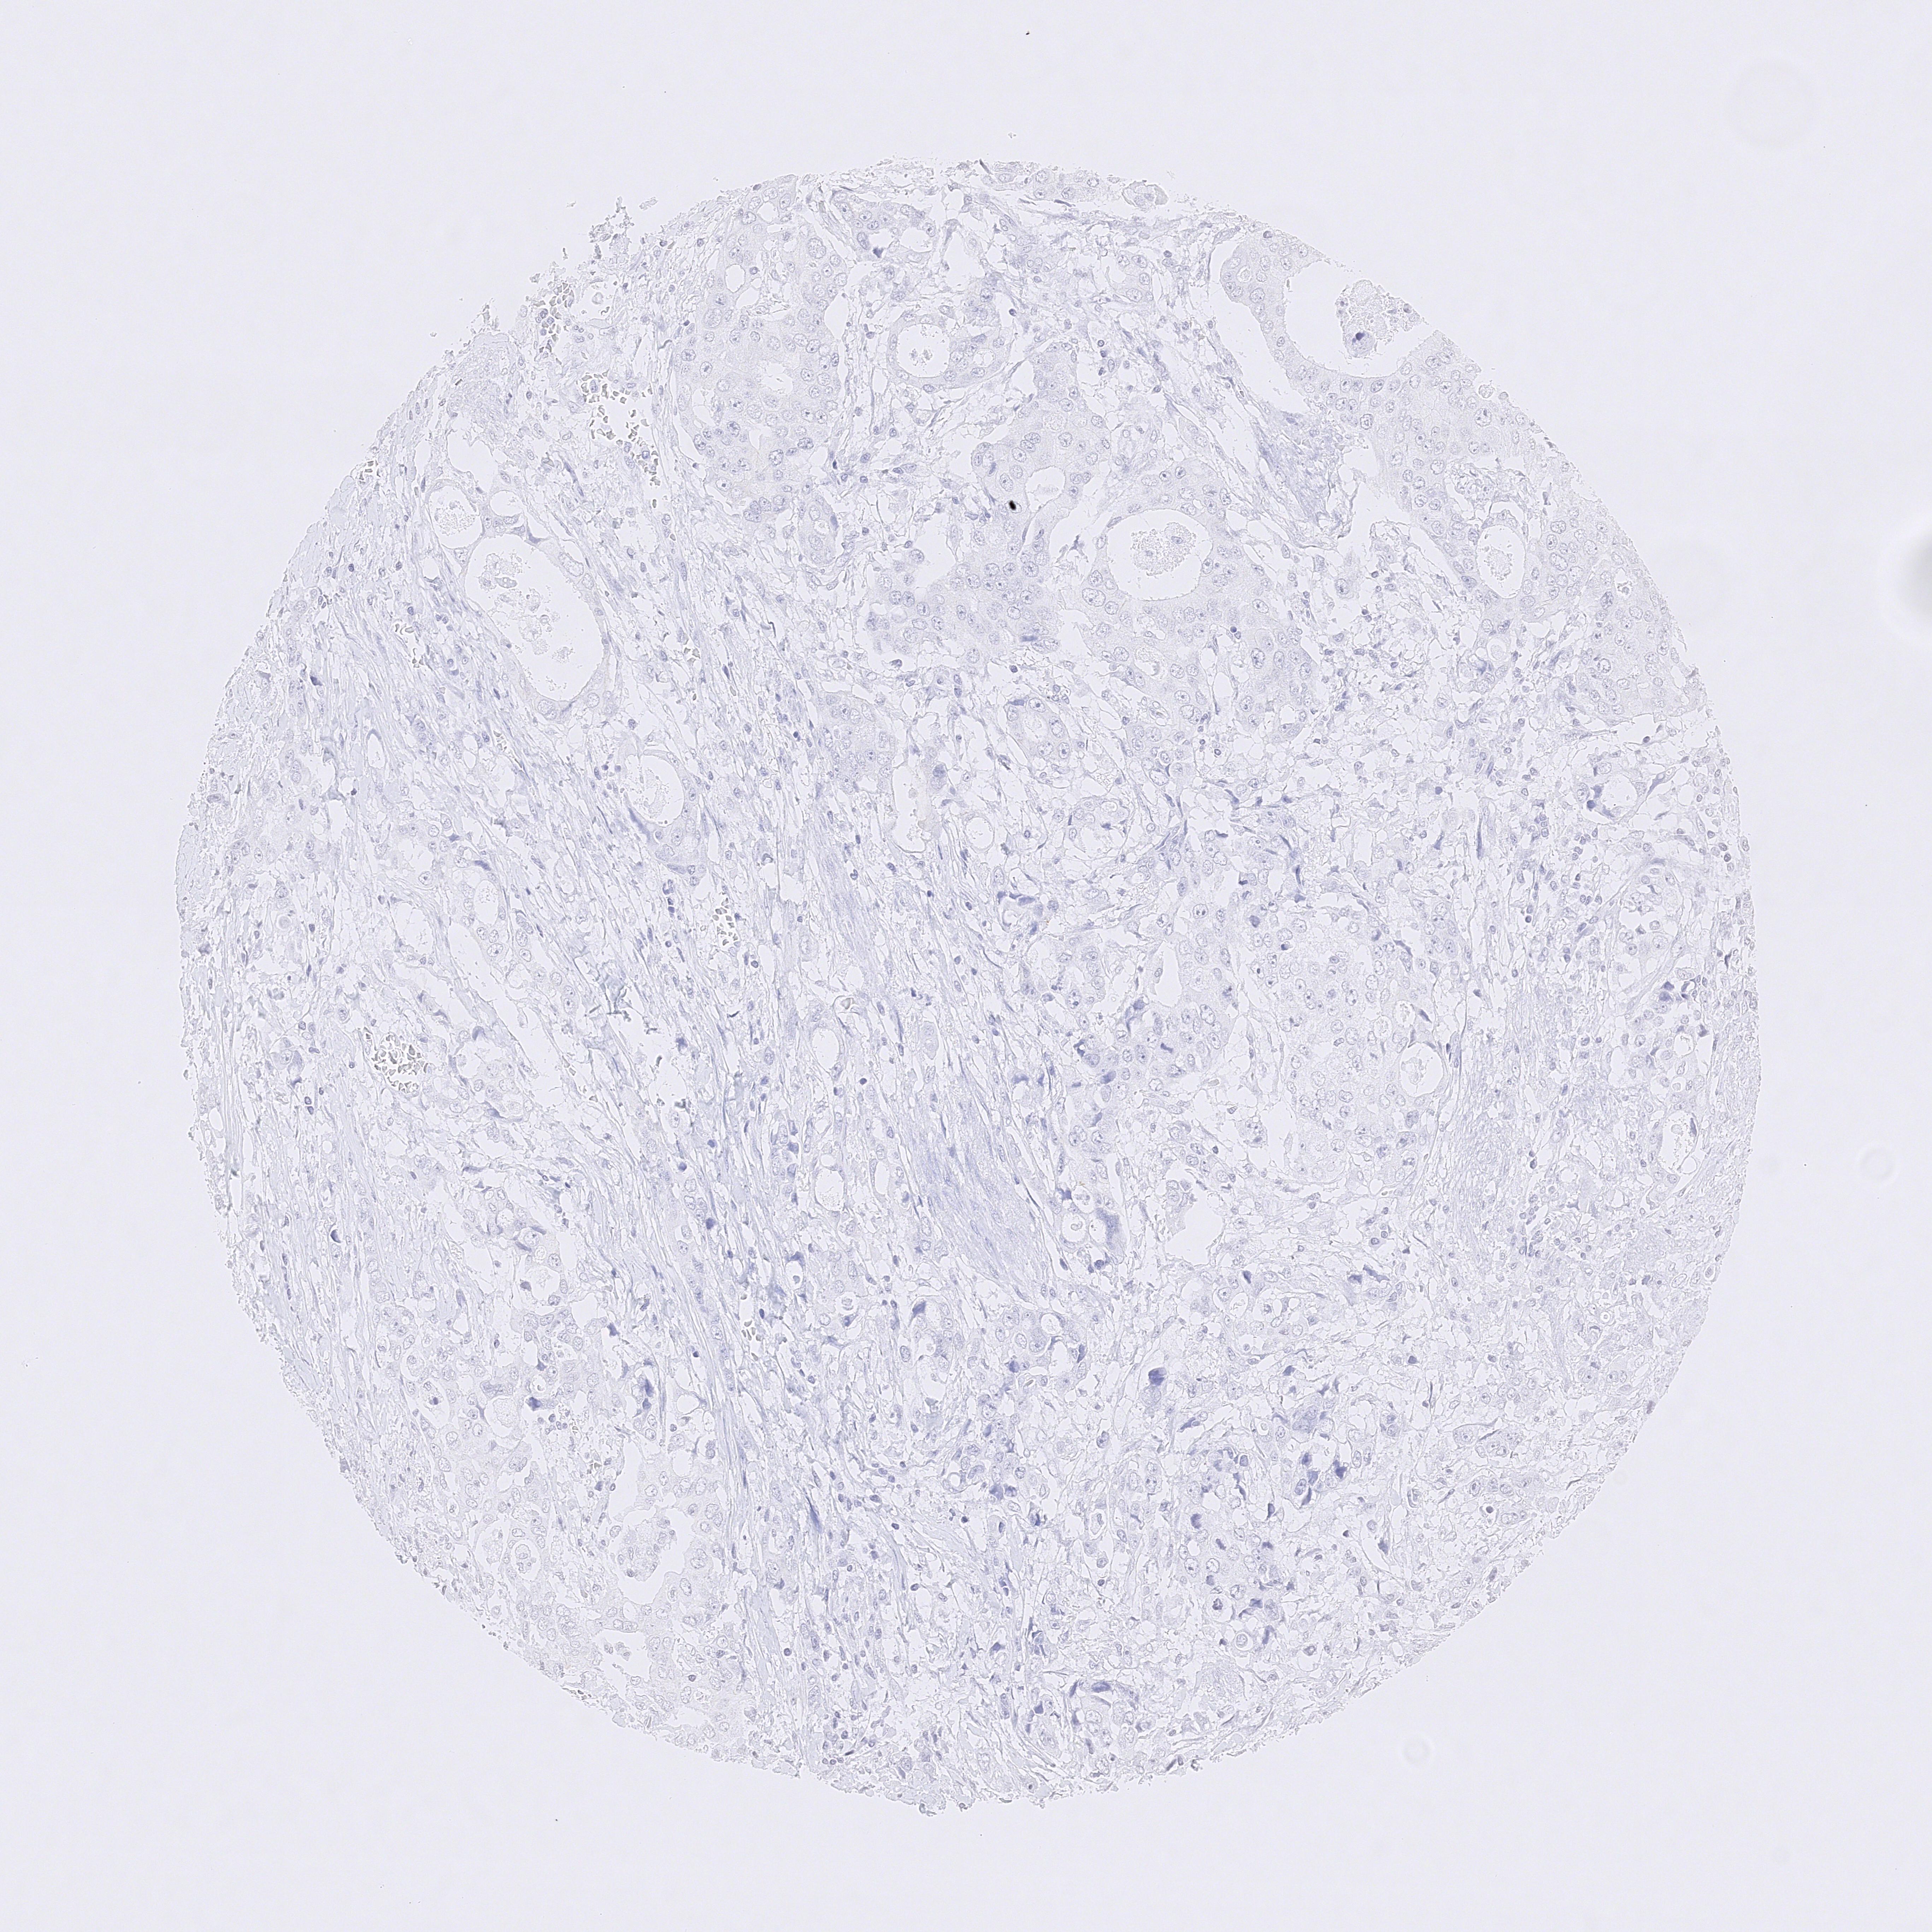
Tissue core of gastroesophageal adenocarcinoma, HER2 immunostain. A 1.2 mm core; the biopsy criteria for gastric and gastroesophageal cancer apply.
{"her2_ihc_score": "0", "interpretation": "negative"}